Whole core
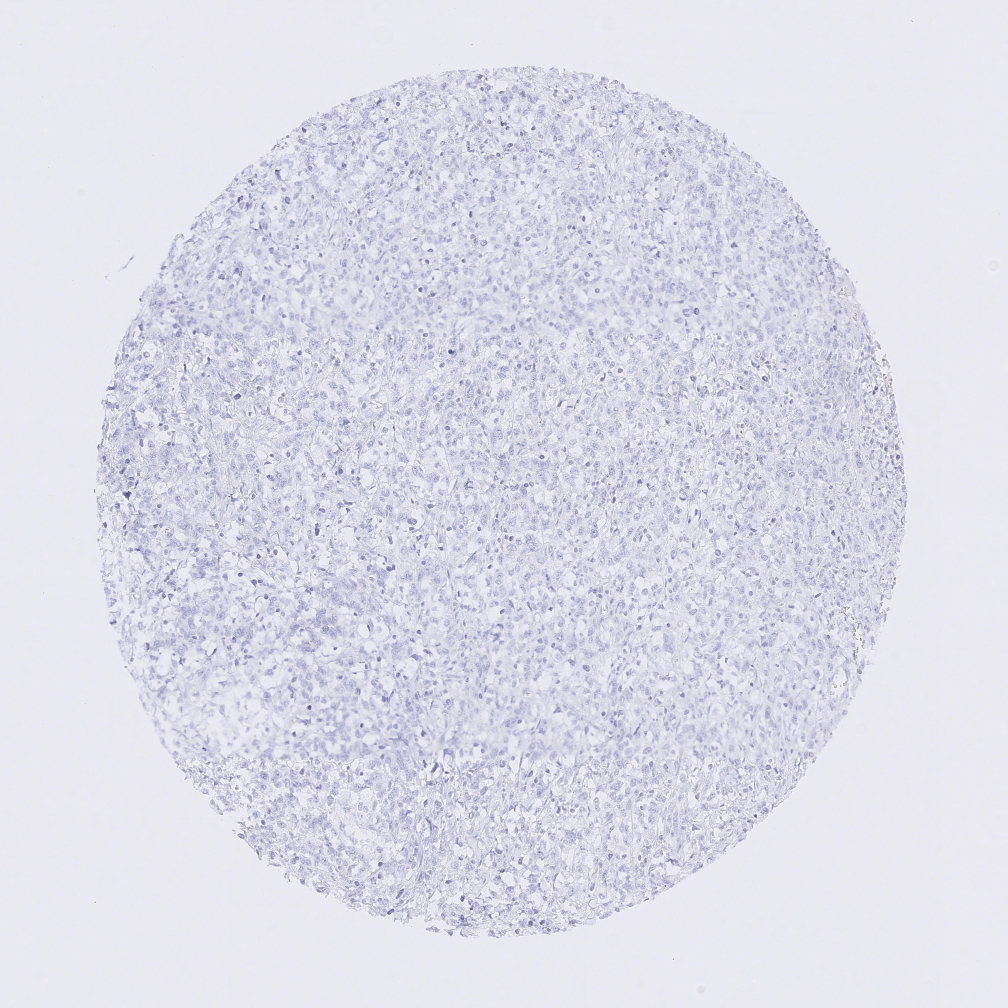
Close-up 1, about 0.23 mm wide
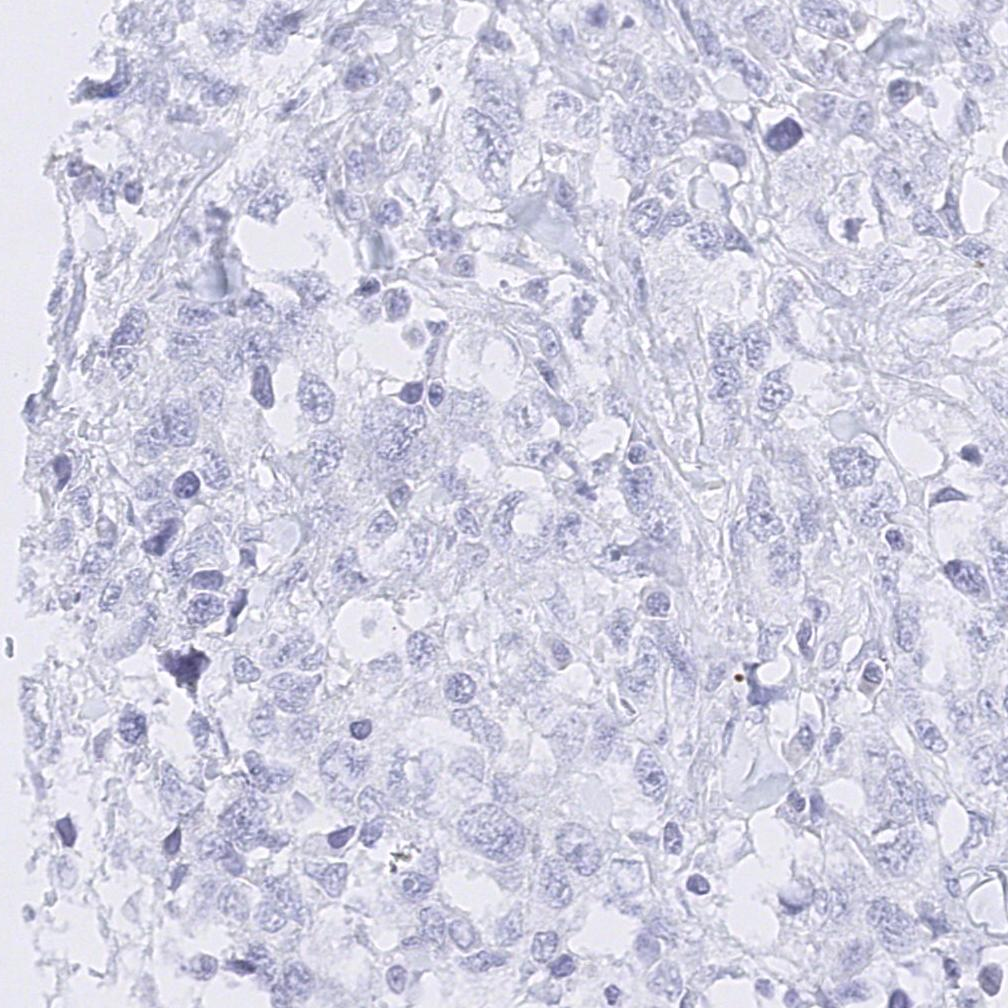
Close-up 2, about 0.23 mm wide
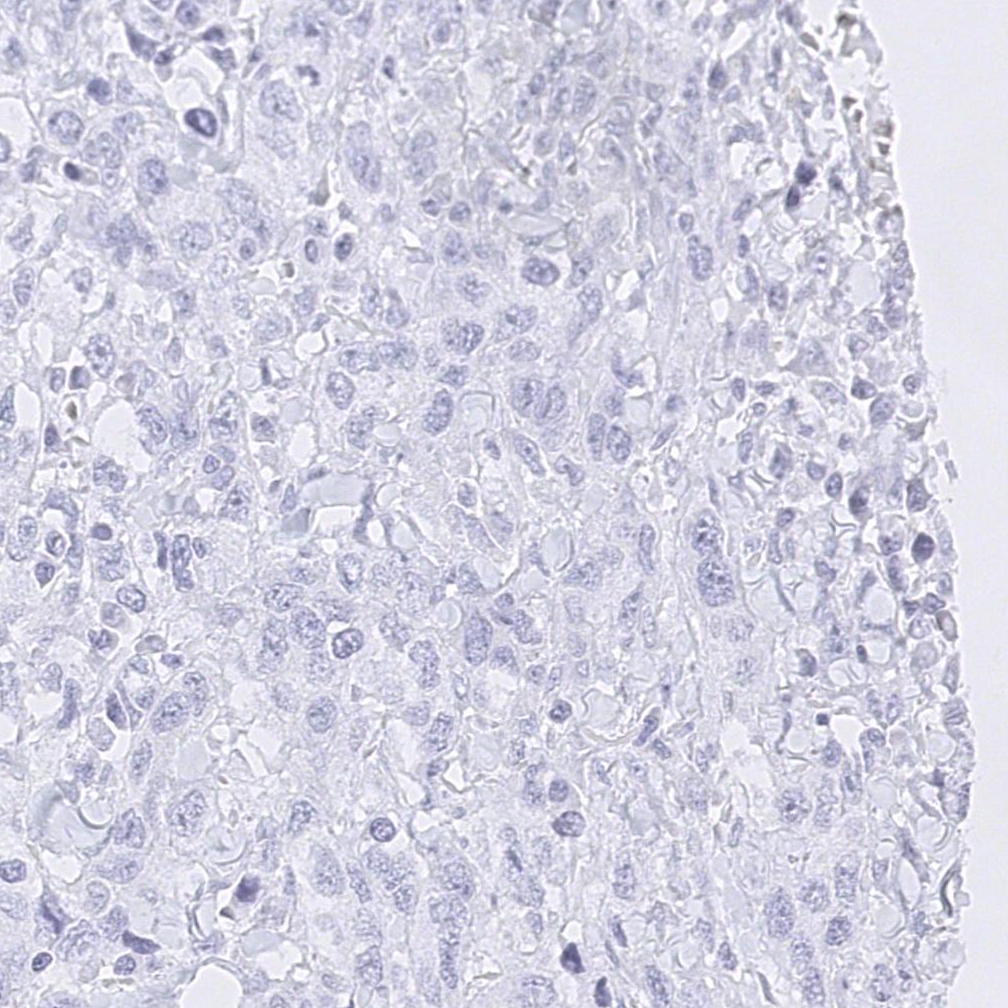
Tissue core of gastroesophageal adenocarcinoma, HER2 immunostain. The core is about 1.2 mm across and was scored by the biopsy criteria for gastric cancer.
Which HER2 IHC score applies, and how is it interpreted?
IHC score 0, negative.